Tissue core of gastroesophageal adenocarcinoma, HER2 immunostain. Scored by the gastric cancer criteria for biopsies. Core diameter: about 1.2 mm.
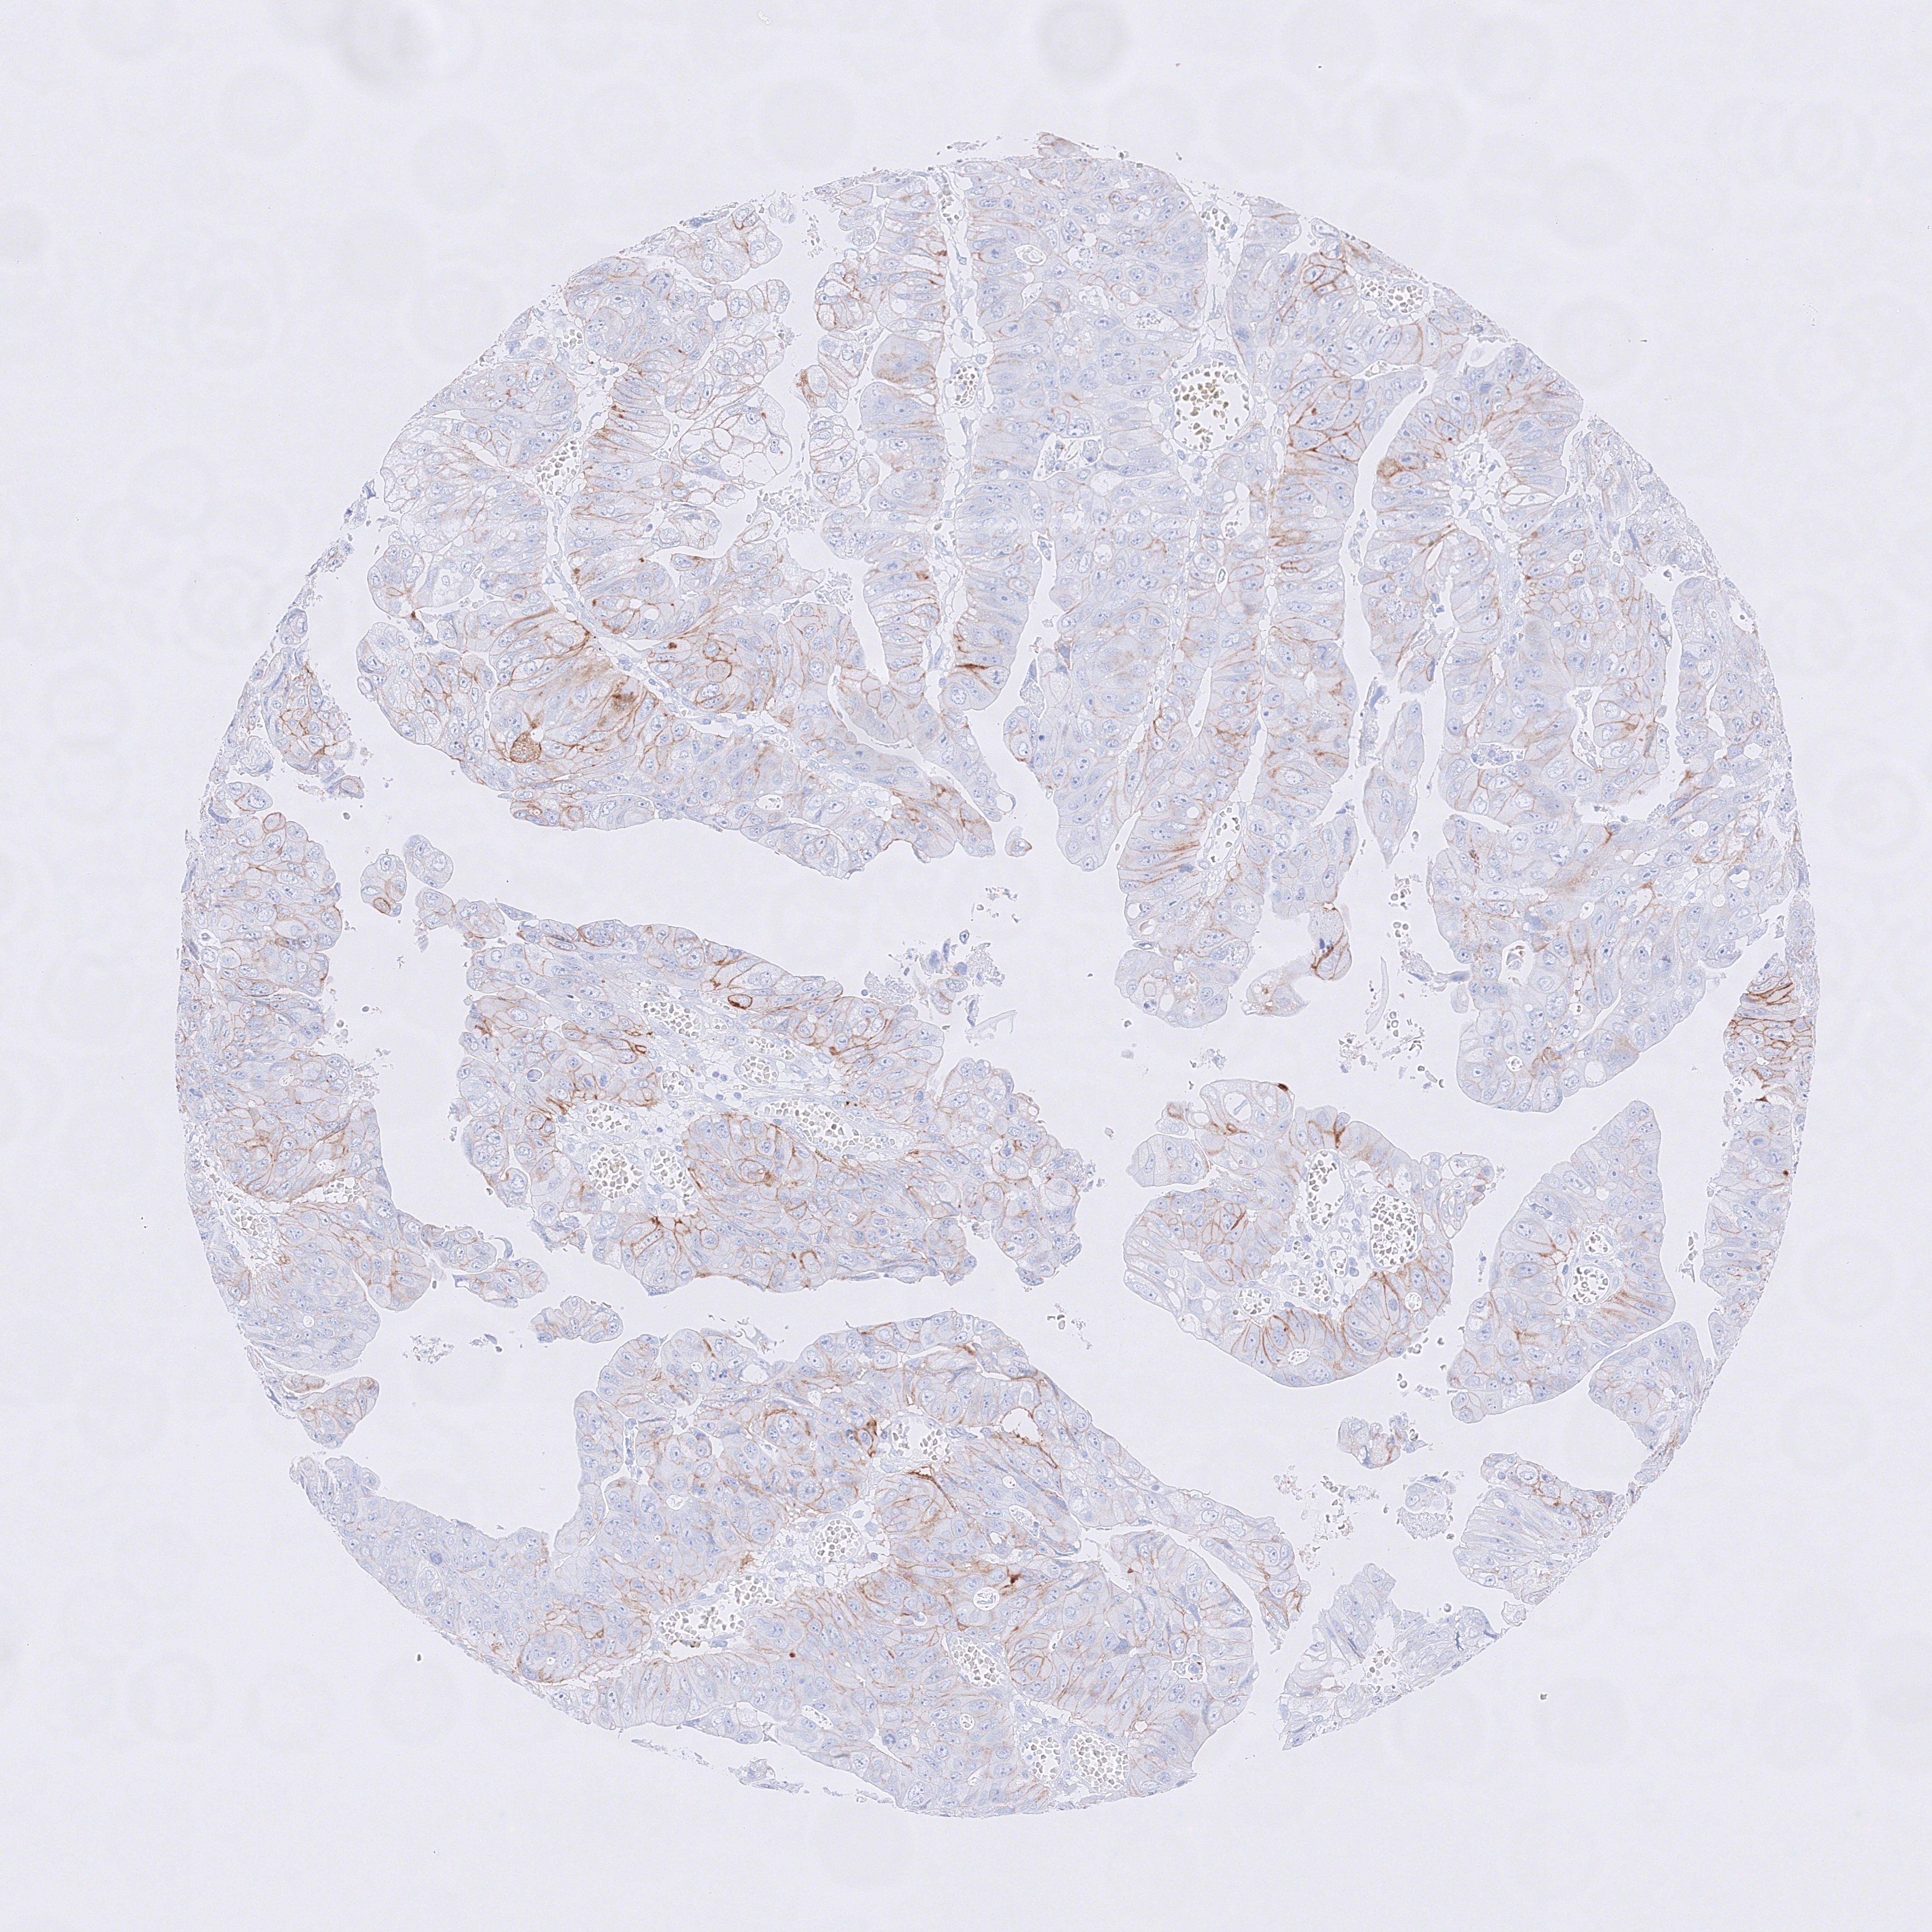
IHC score 2+, equivocal.
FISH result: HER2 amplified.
Final HER2 status: positive.